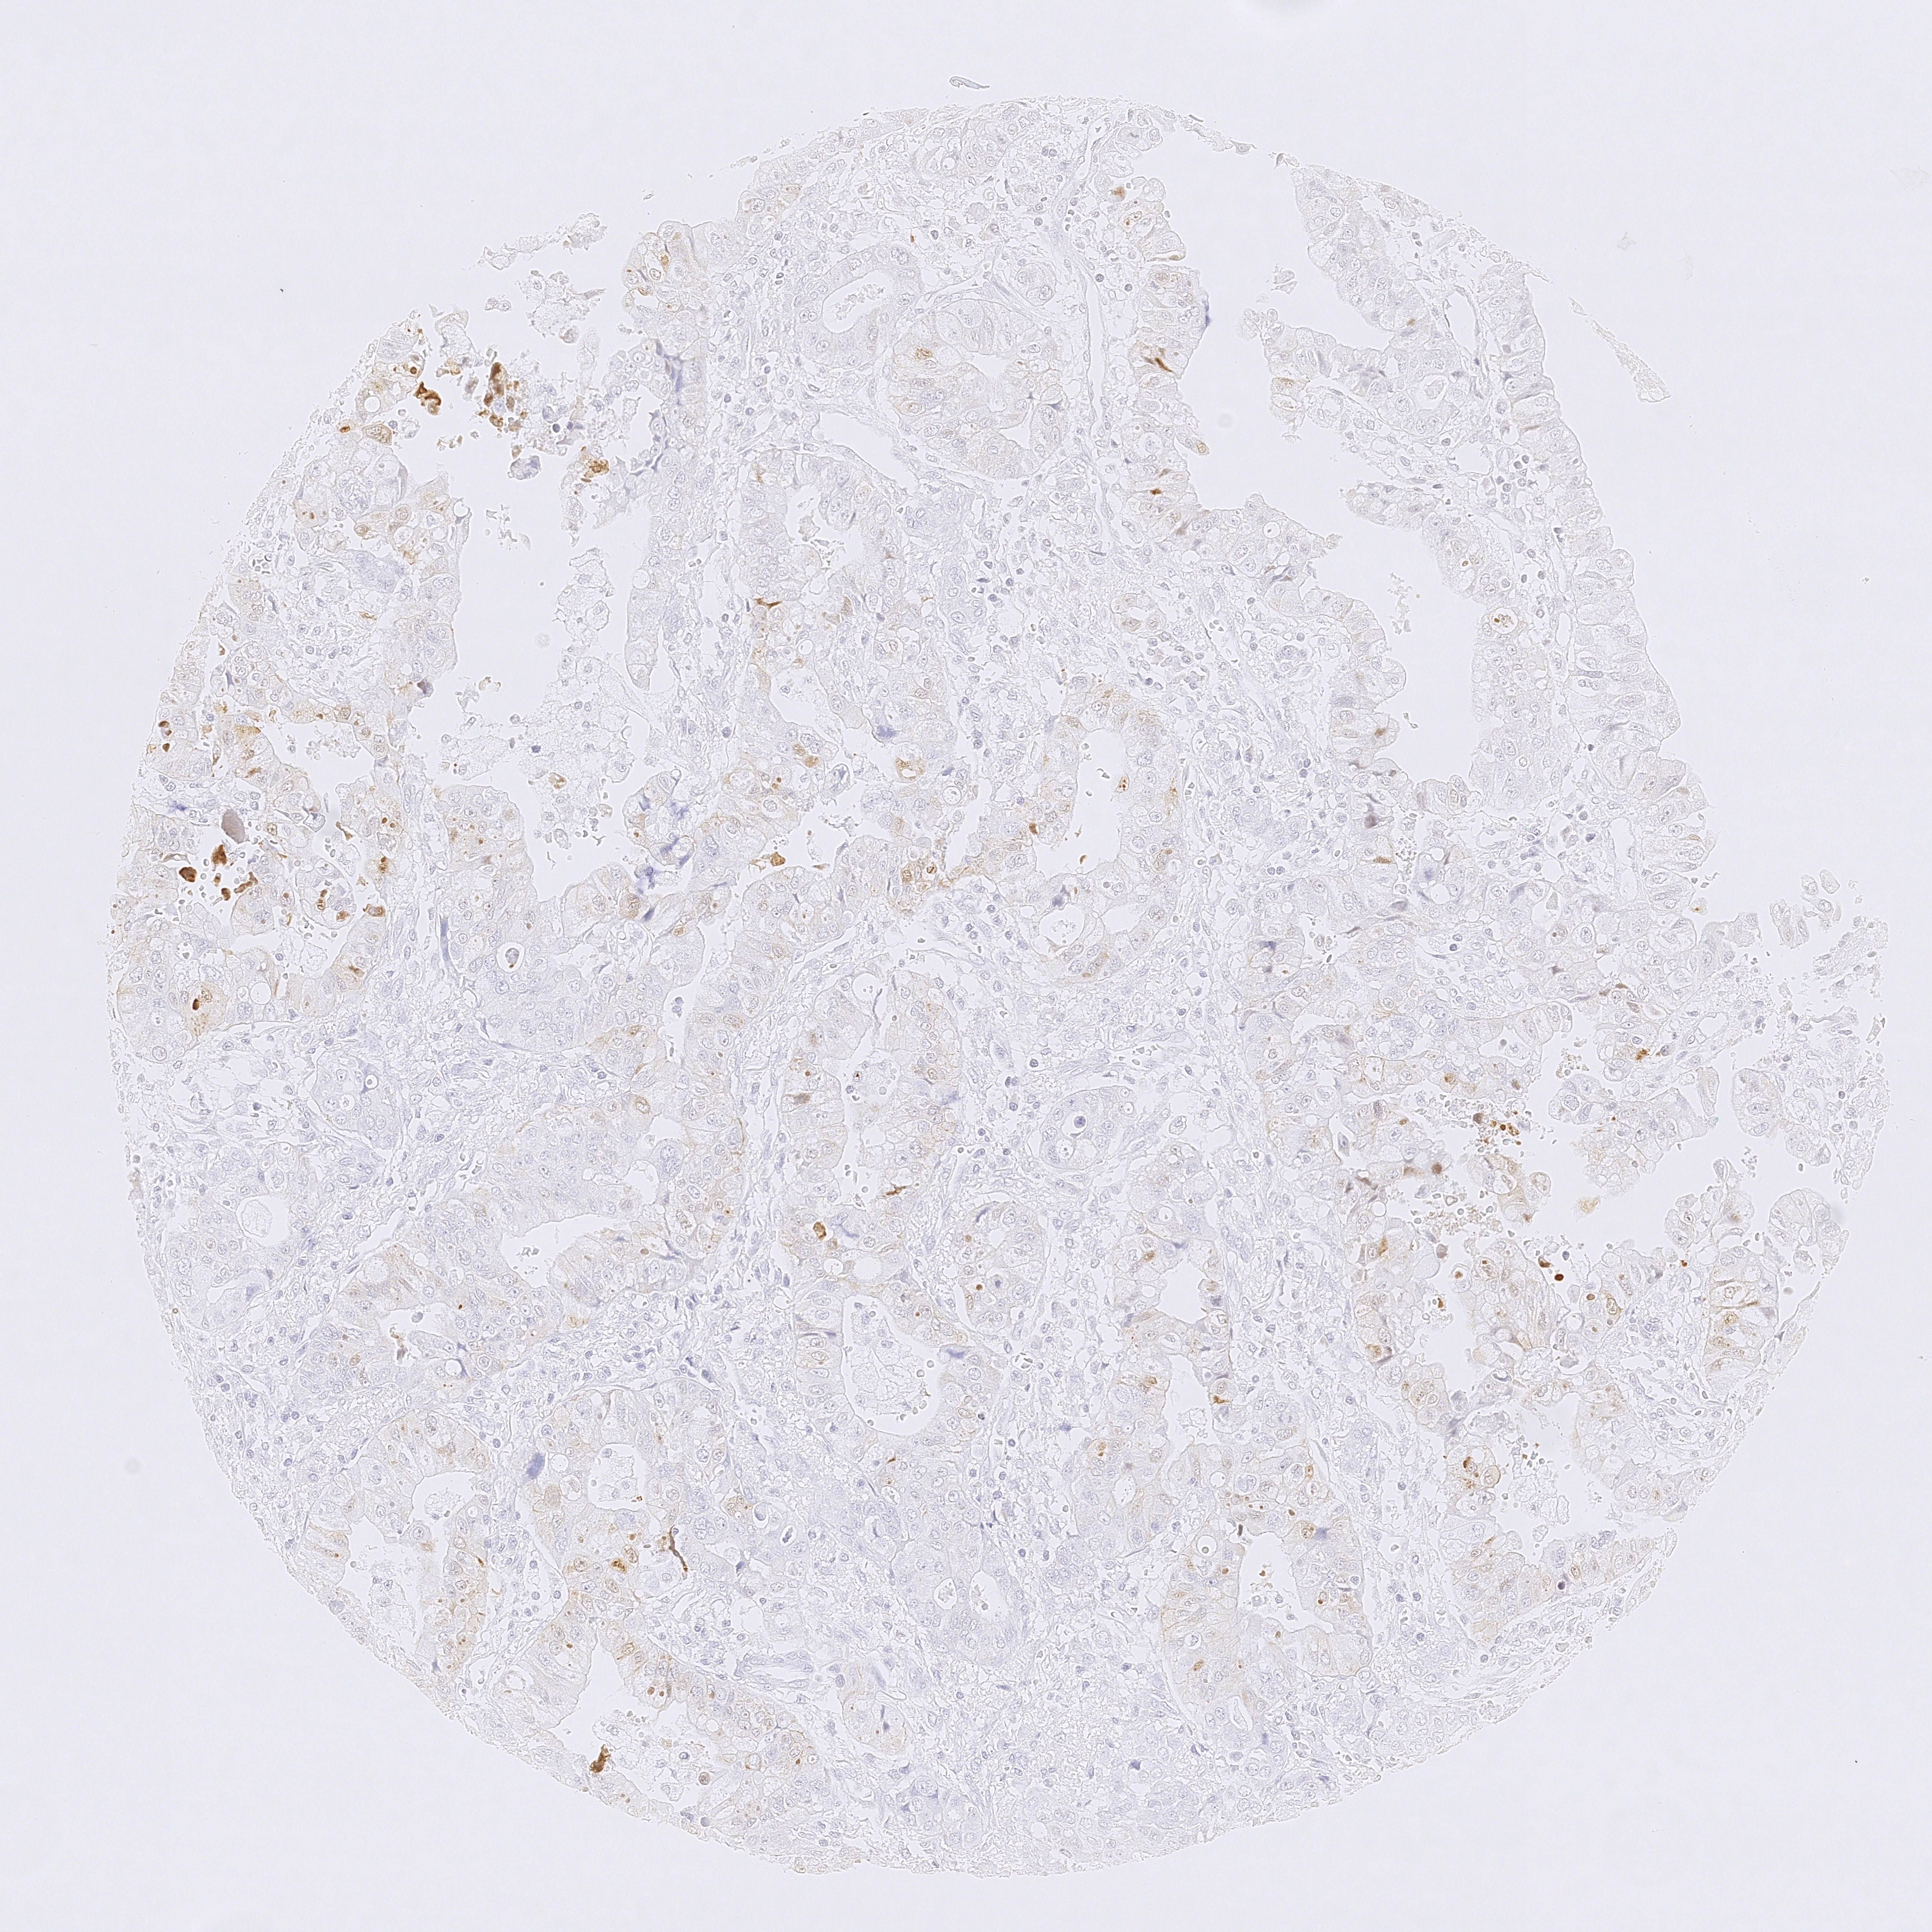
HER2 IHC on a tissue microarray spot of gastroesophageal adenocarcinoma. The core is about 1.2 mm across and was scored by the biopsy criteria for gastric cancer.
{"her2_score": "0", "interpretation": "negative"}